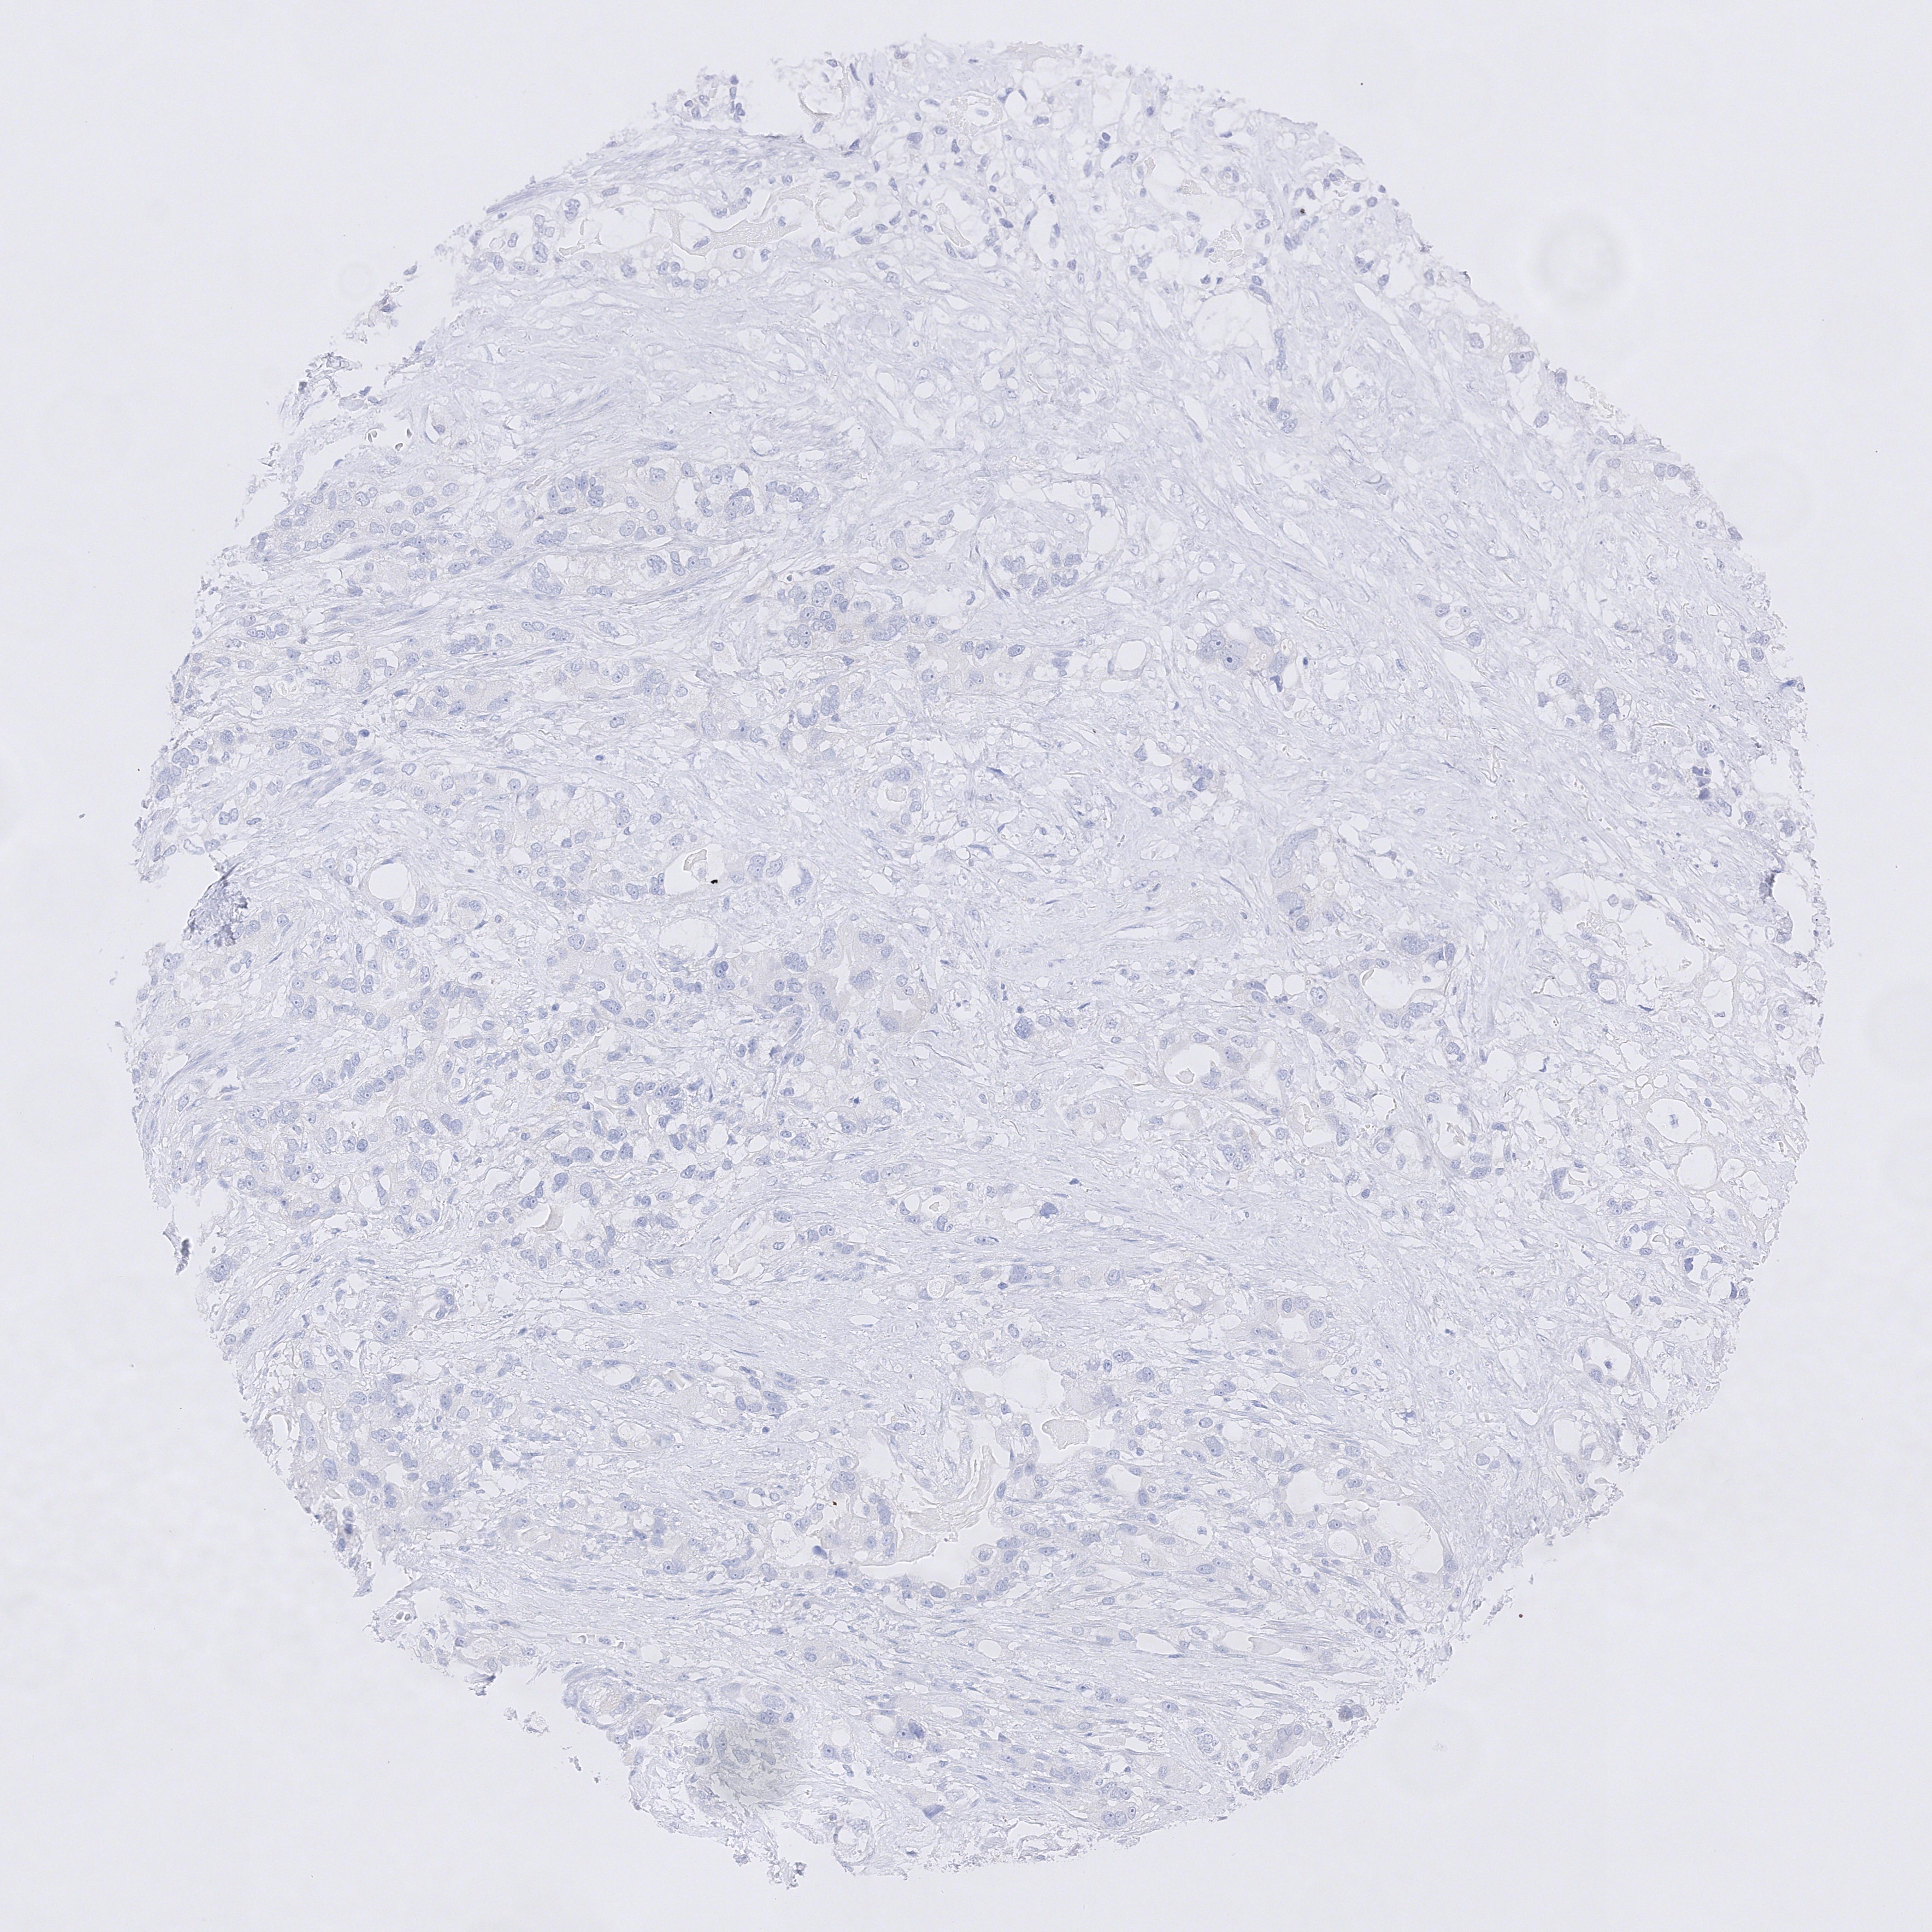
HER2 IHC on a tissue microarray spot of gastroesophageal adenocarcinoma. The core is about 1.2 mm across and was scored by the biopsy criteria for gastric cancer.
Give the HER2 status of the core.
The core is HER2-negative.